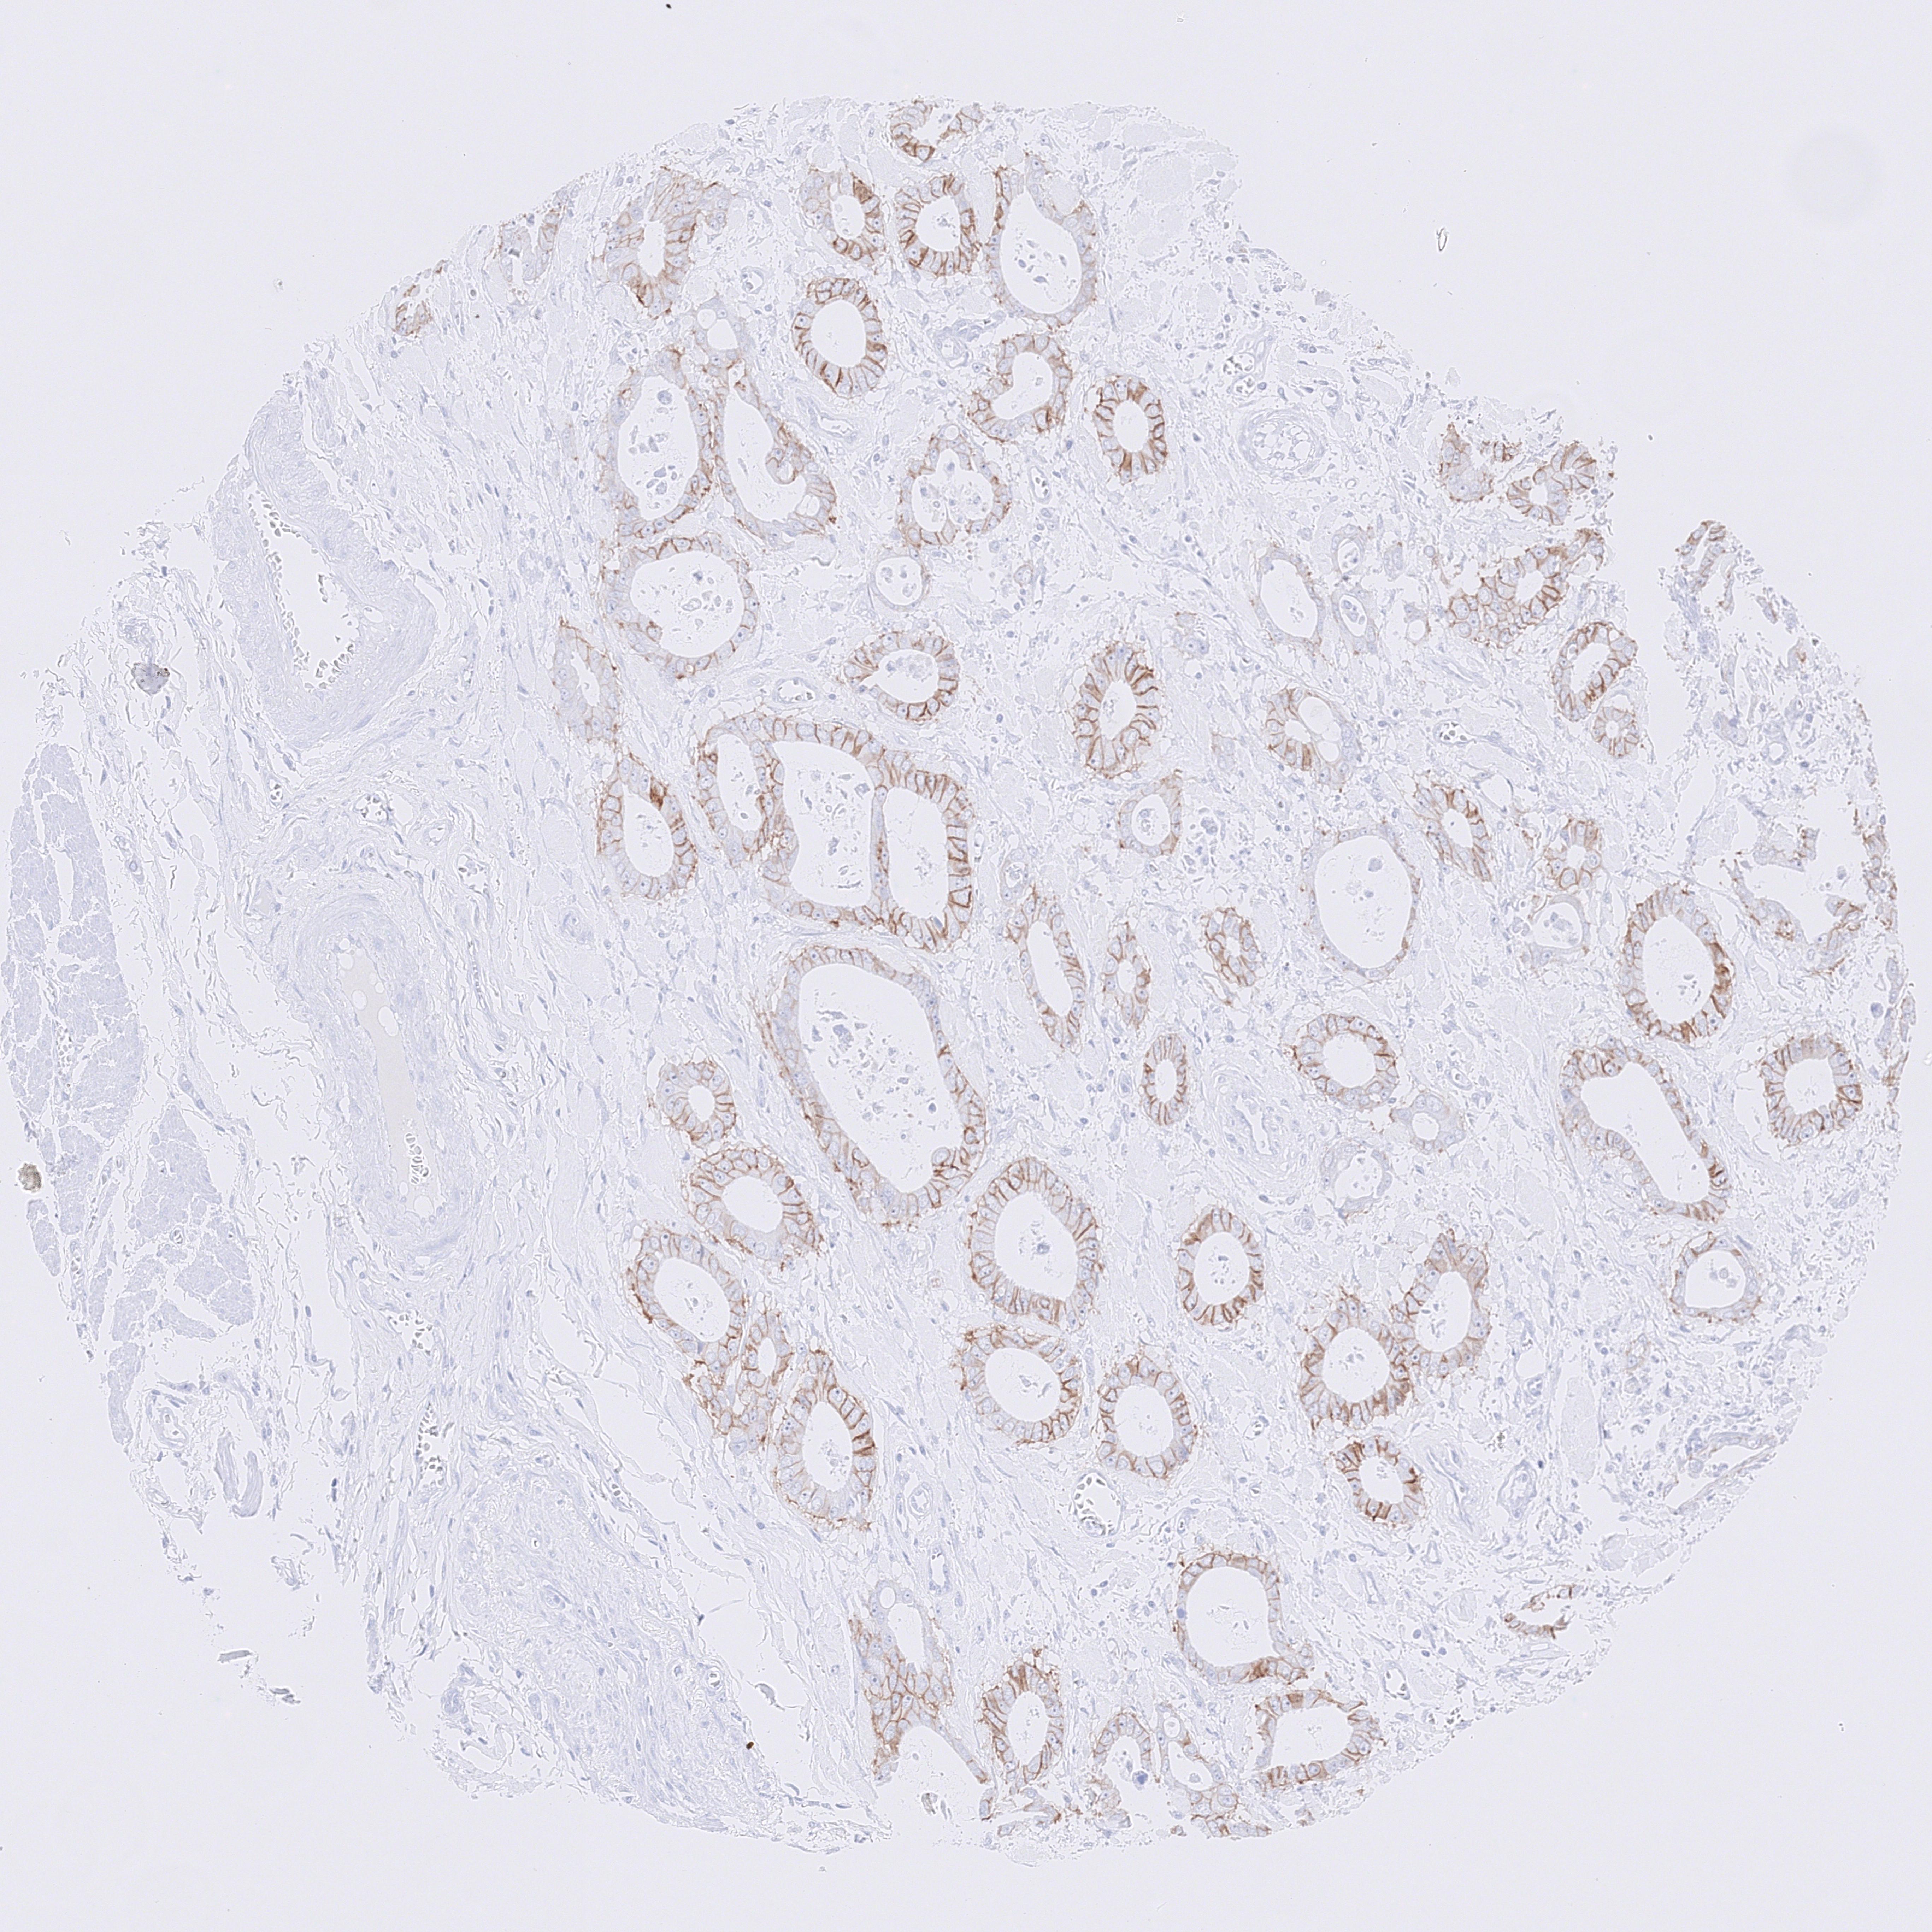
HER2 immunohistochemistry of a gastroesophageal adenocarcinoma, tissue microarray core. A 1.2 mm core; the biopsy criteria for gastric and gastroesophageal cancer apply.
HER2 score: 3+ (positive).